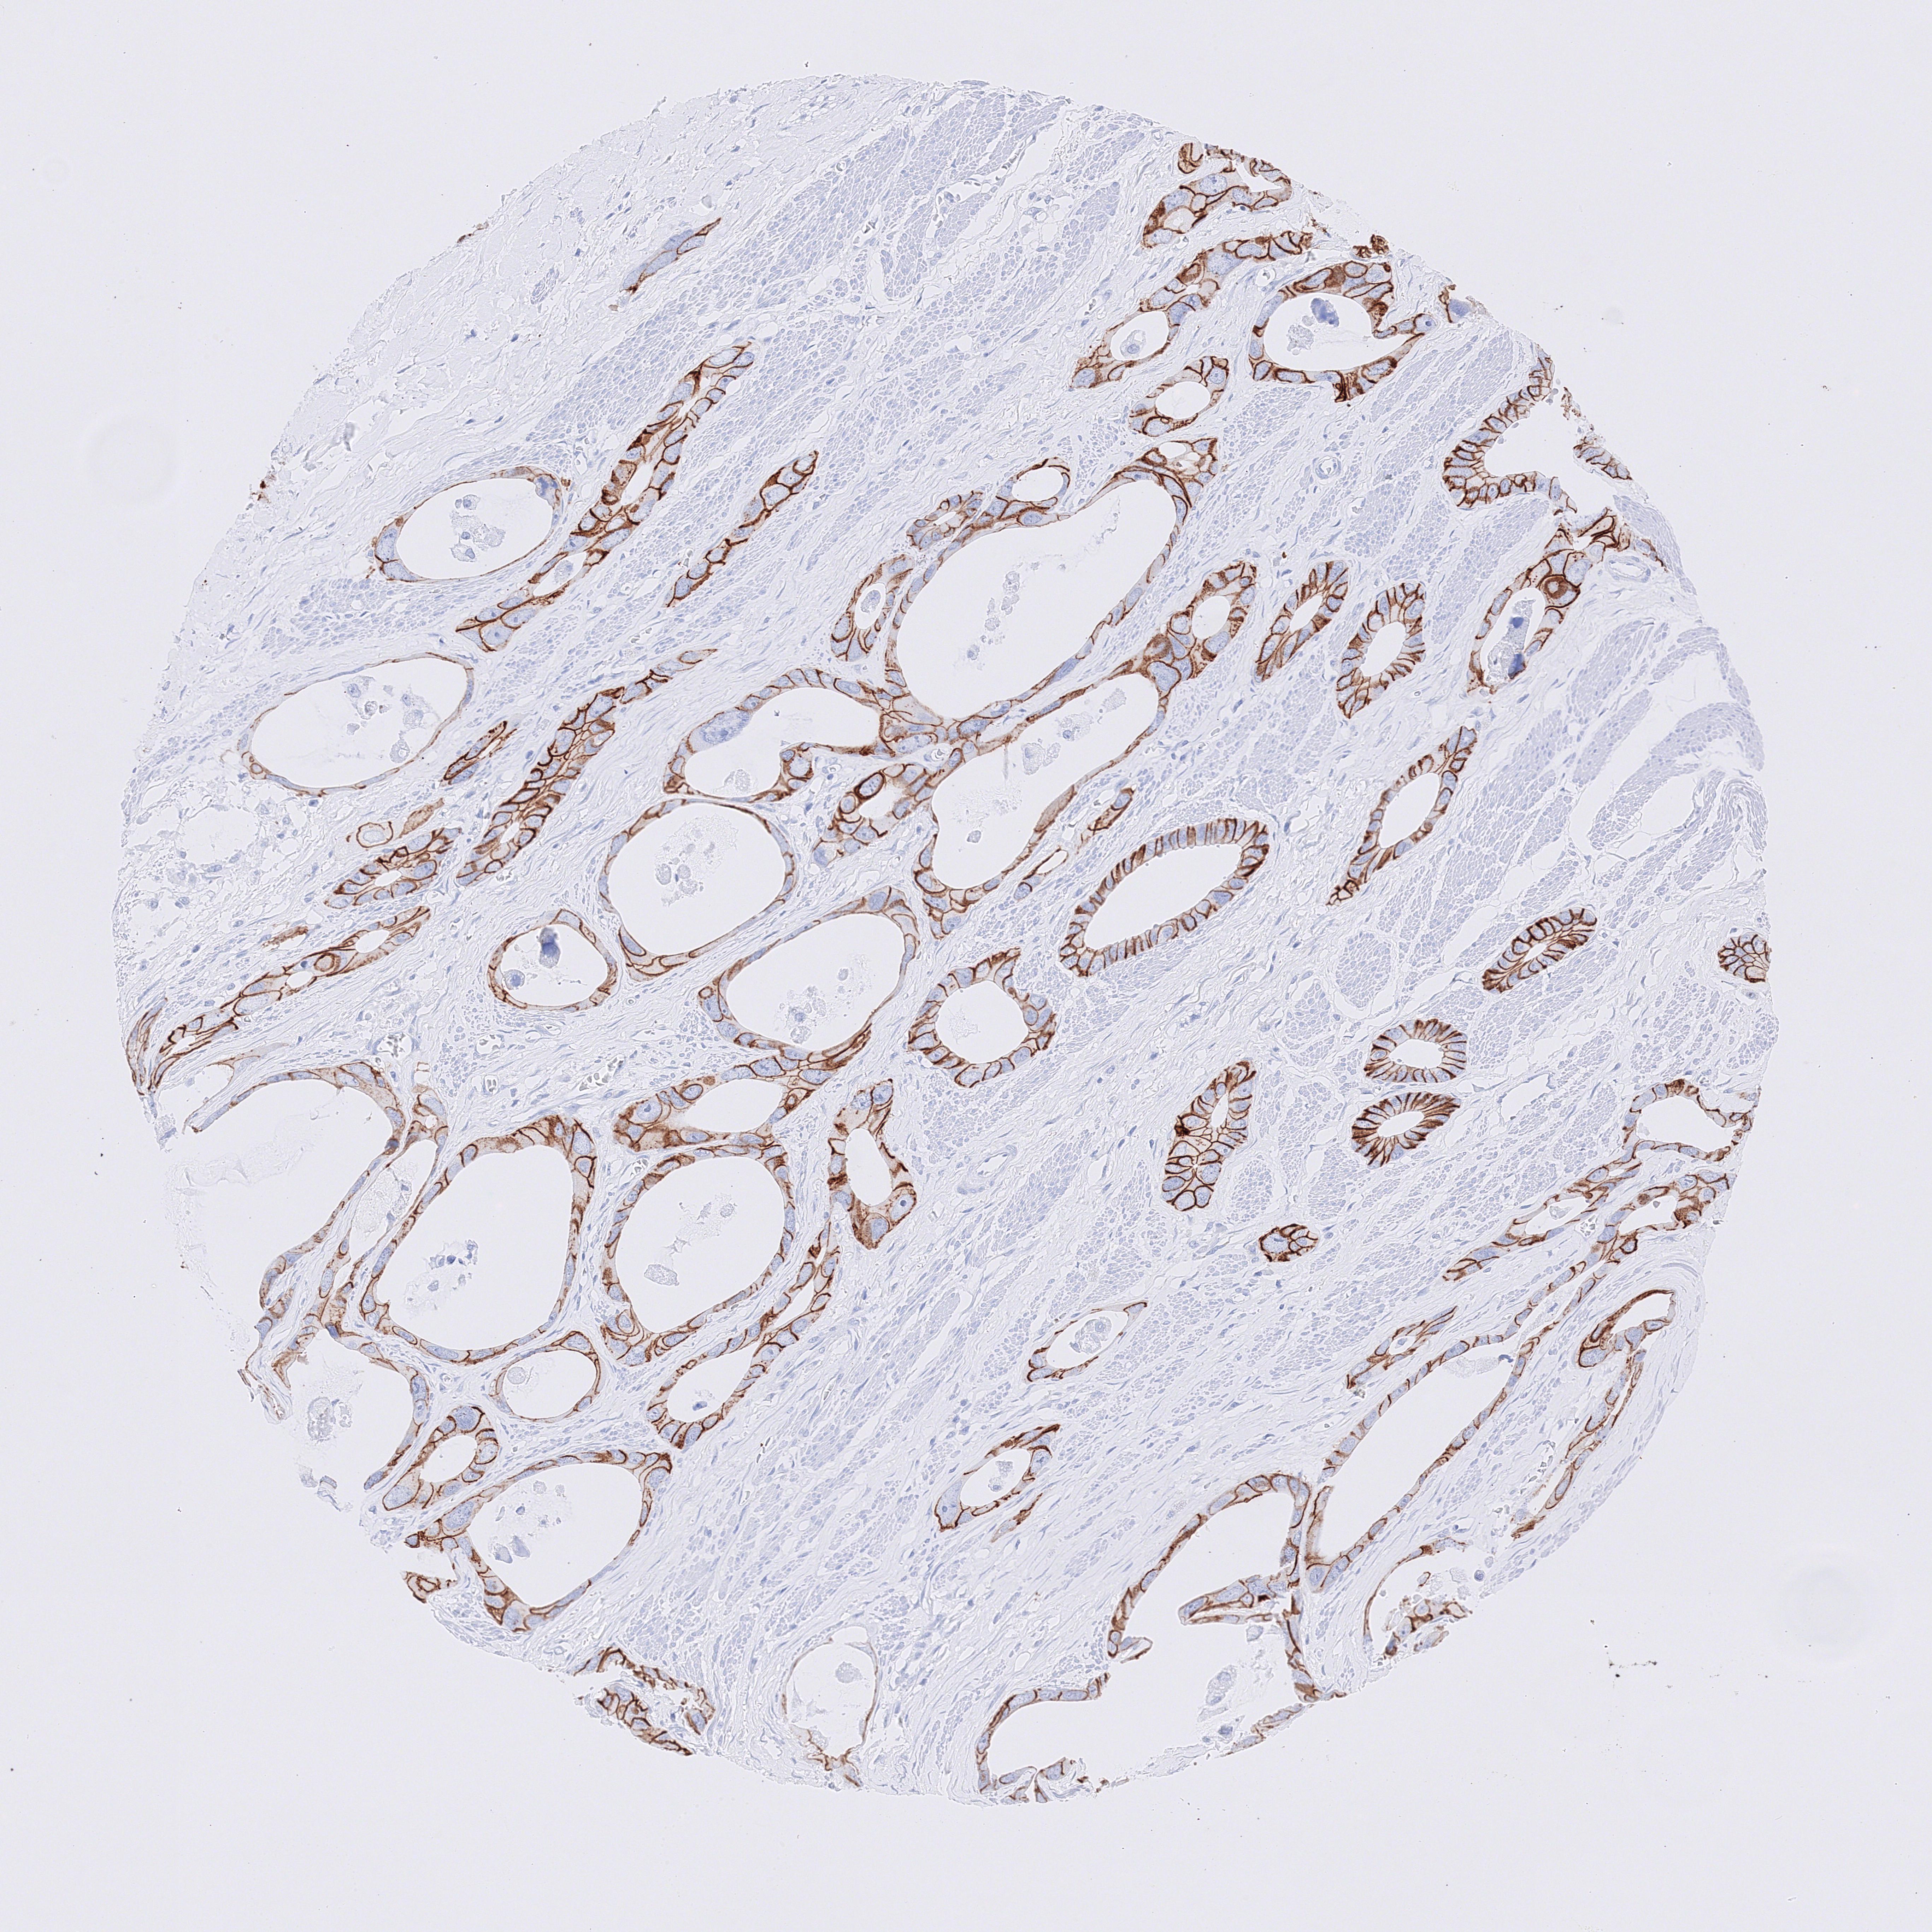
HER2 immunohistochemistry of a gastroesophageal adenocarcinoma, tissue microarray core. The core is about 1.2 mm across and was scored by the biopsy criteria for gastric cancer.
Positive for HER2 by immunohistochemistry (score 3+).